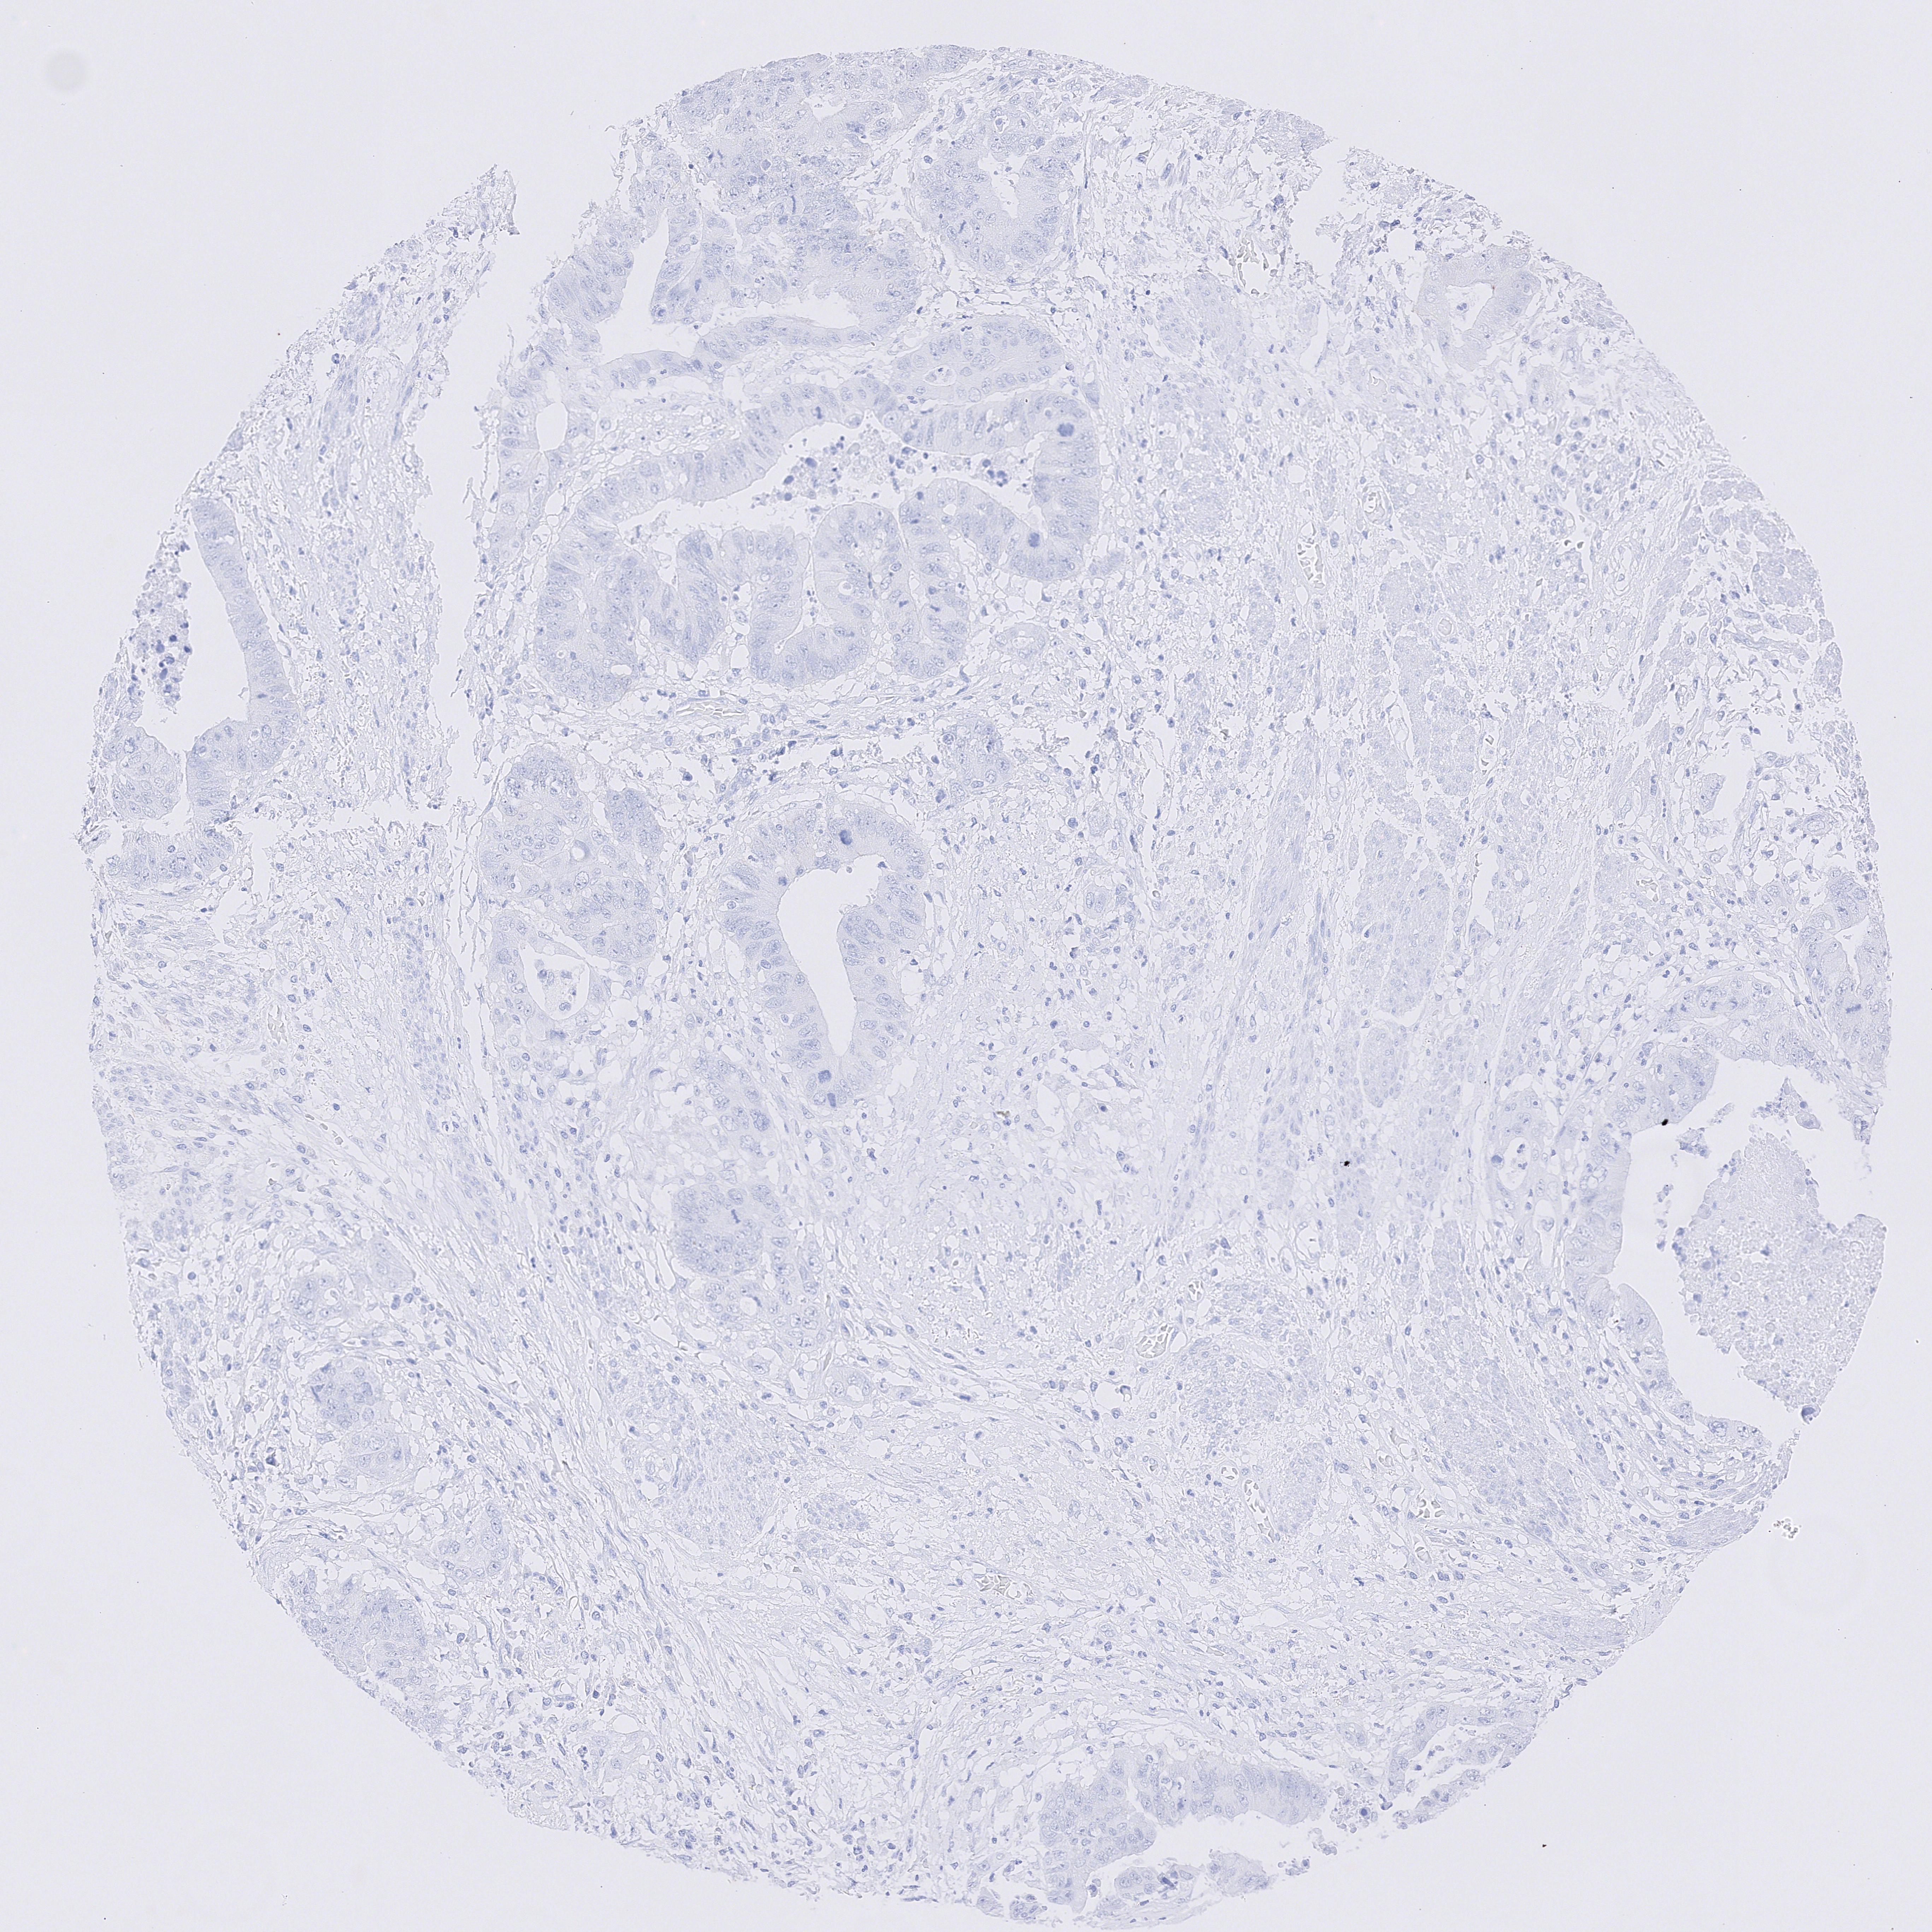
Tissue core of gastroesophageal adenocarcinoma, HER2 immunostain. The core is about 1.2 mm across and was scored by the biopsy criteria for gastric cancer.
IHC score 0, negative.